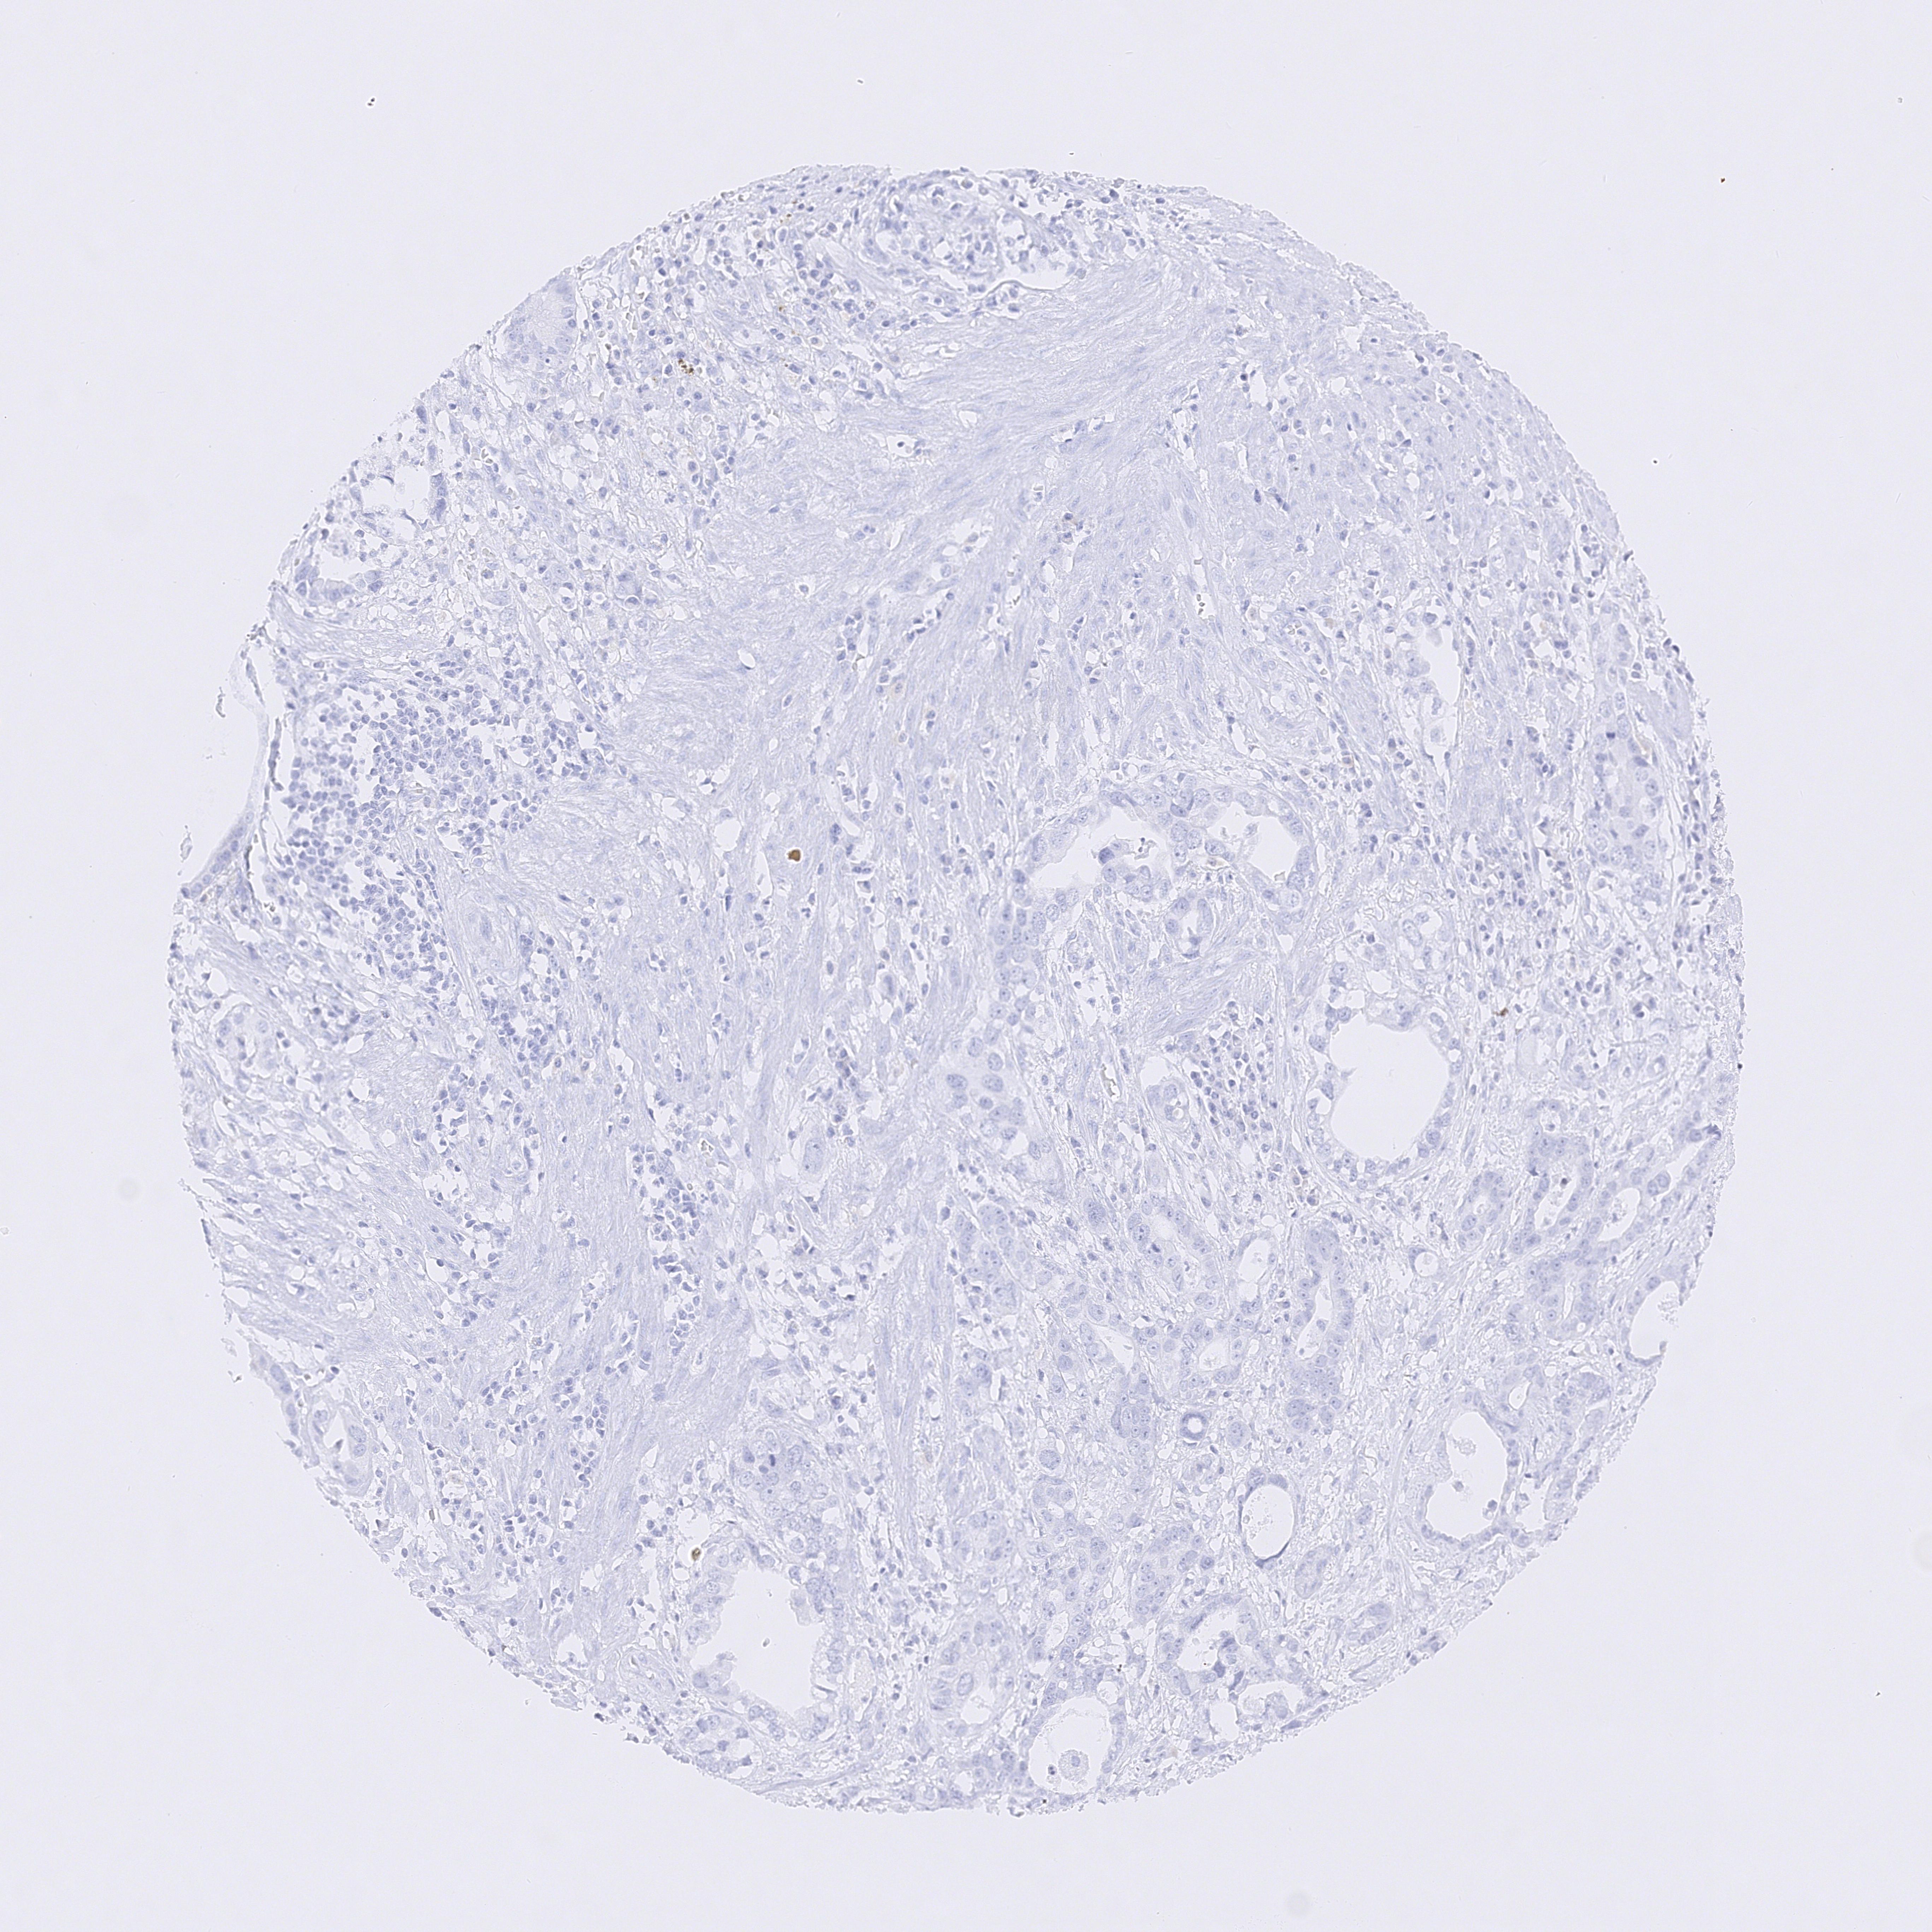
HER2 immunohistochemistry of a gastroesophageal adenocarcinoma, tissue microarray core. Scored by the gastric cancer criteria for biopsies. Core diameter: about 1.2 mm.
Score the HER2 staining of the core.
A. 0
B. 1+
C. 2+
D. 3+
A. 0